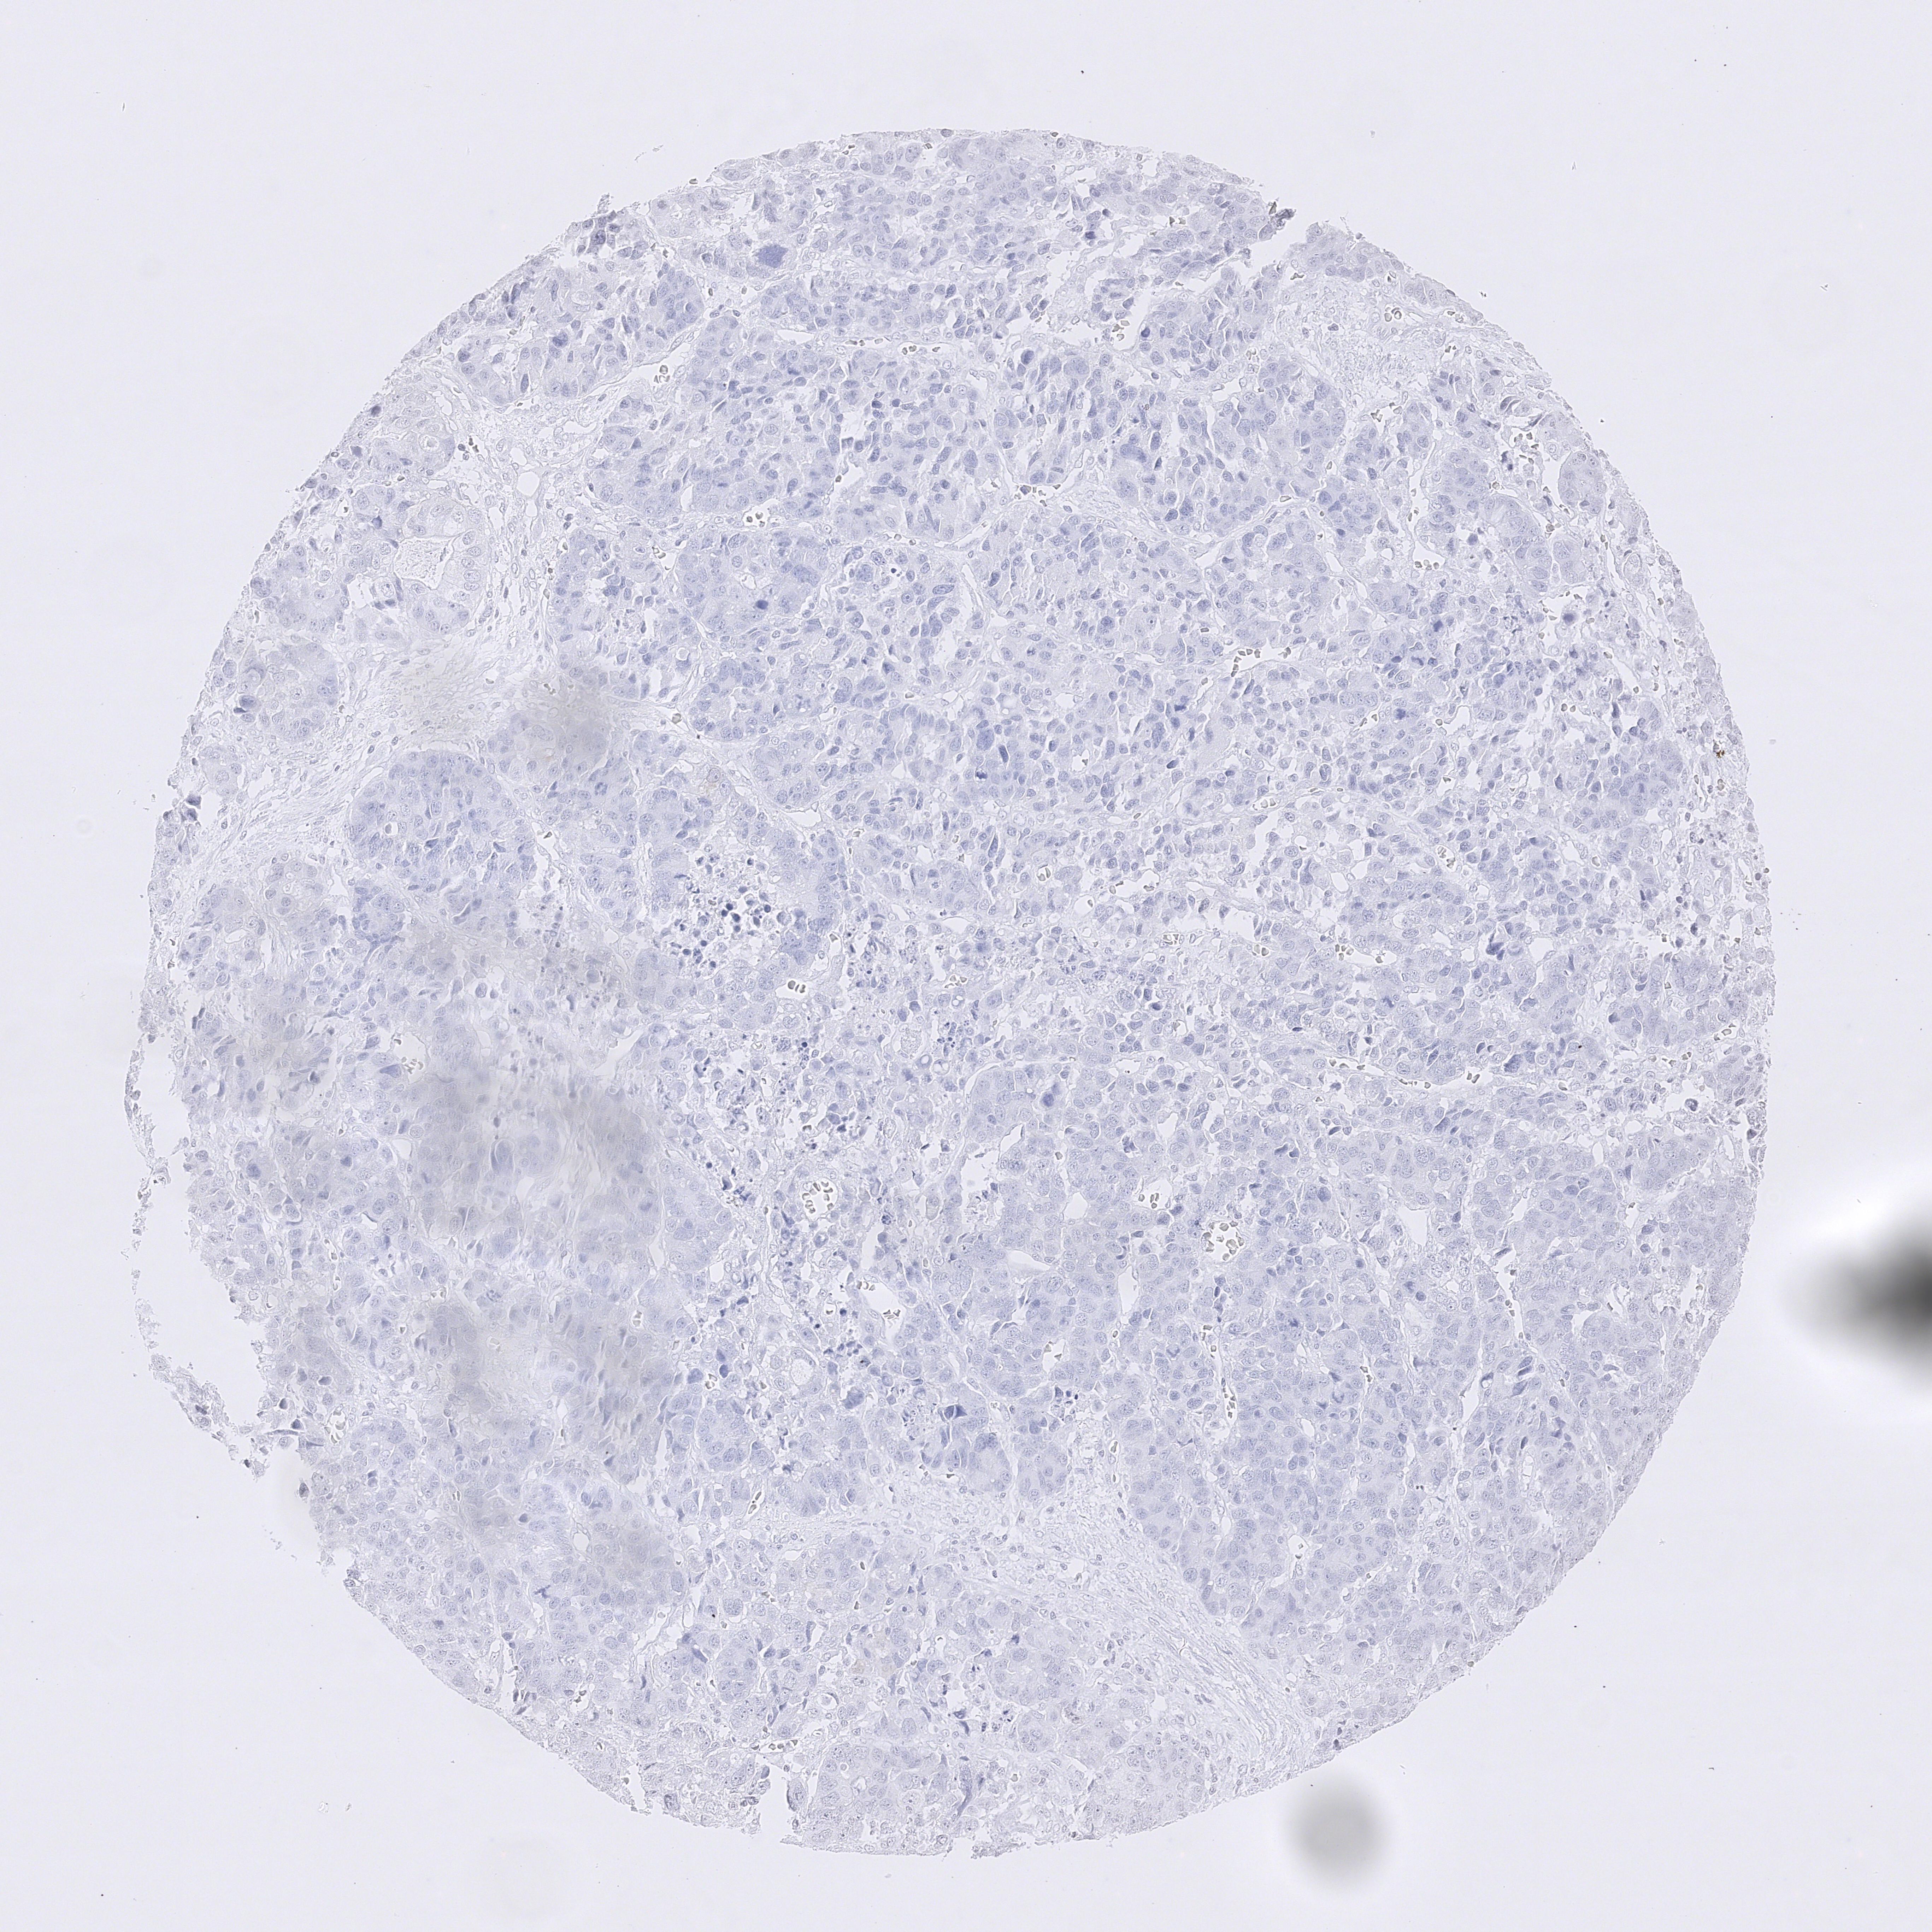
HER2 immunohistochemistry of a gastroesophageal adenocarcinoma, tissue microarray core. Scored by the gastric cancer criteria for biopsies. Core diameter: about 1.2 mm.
{"her2_score": "0", "interpretation": "negative"}